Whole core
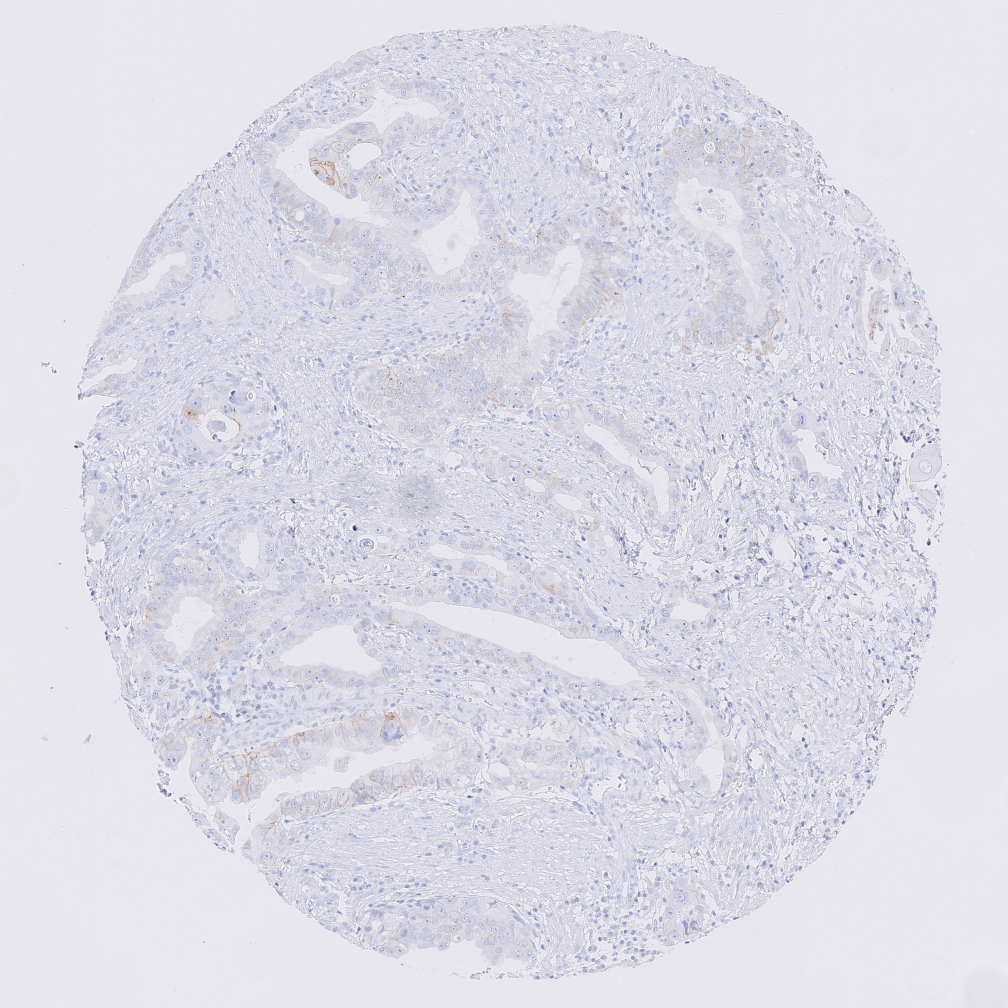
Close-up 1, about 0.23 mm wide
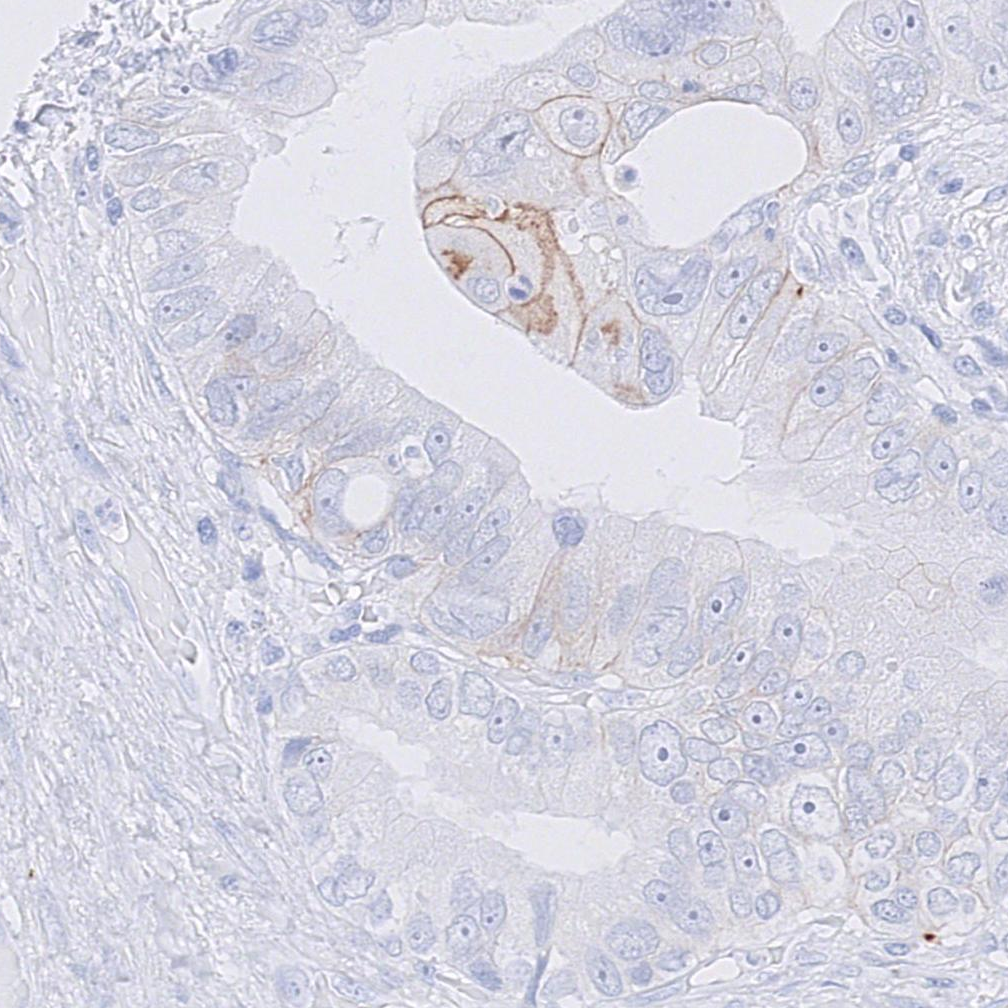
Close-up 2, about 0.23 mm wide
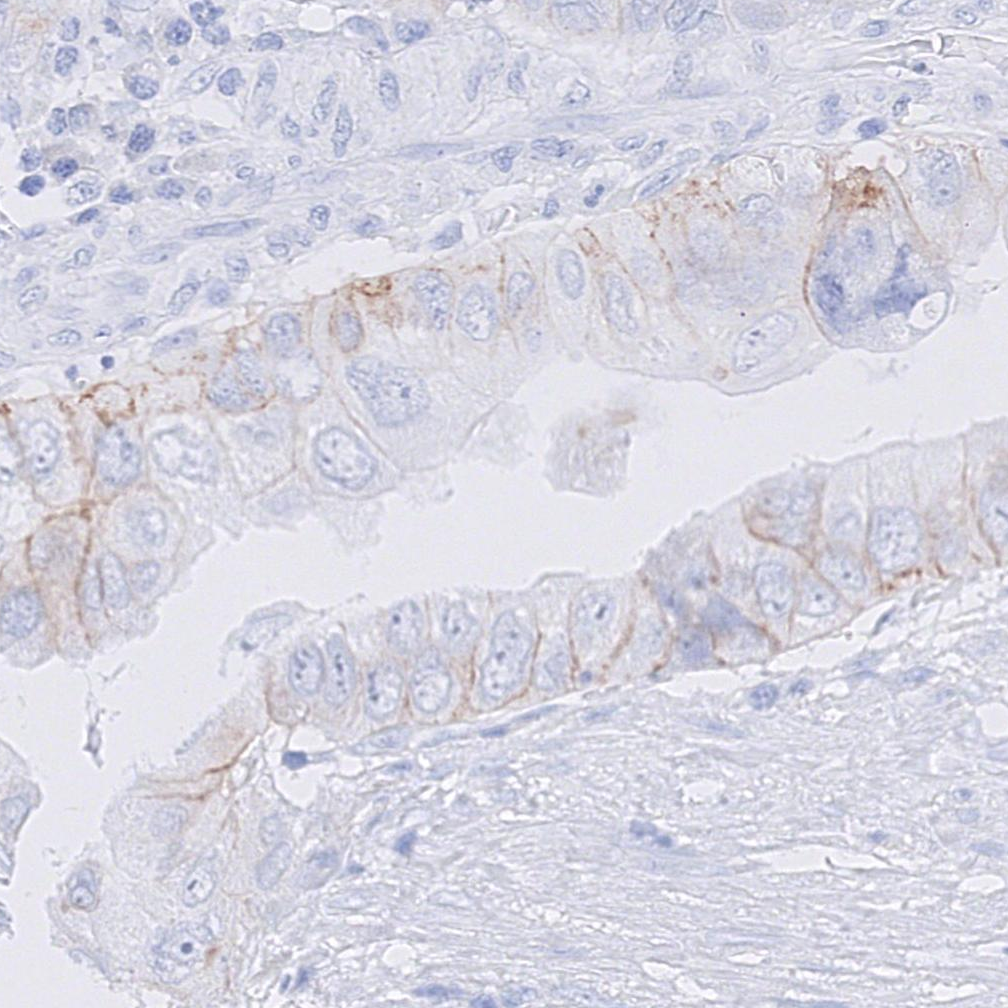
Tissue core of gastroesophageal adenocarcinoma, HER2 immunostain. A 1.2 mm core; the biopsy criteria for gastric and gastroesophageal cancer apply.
HER2 score: 2+
Interpretation: equivocal
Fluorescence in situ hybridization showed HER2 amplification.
IHC 2+ with this result gives a final HER2 status of positive.